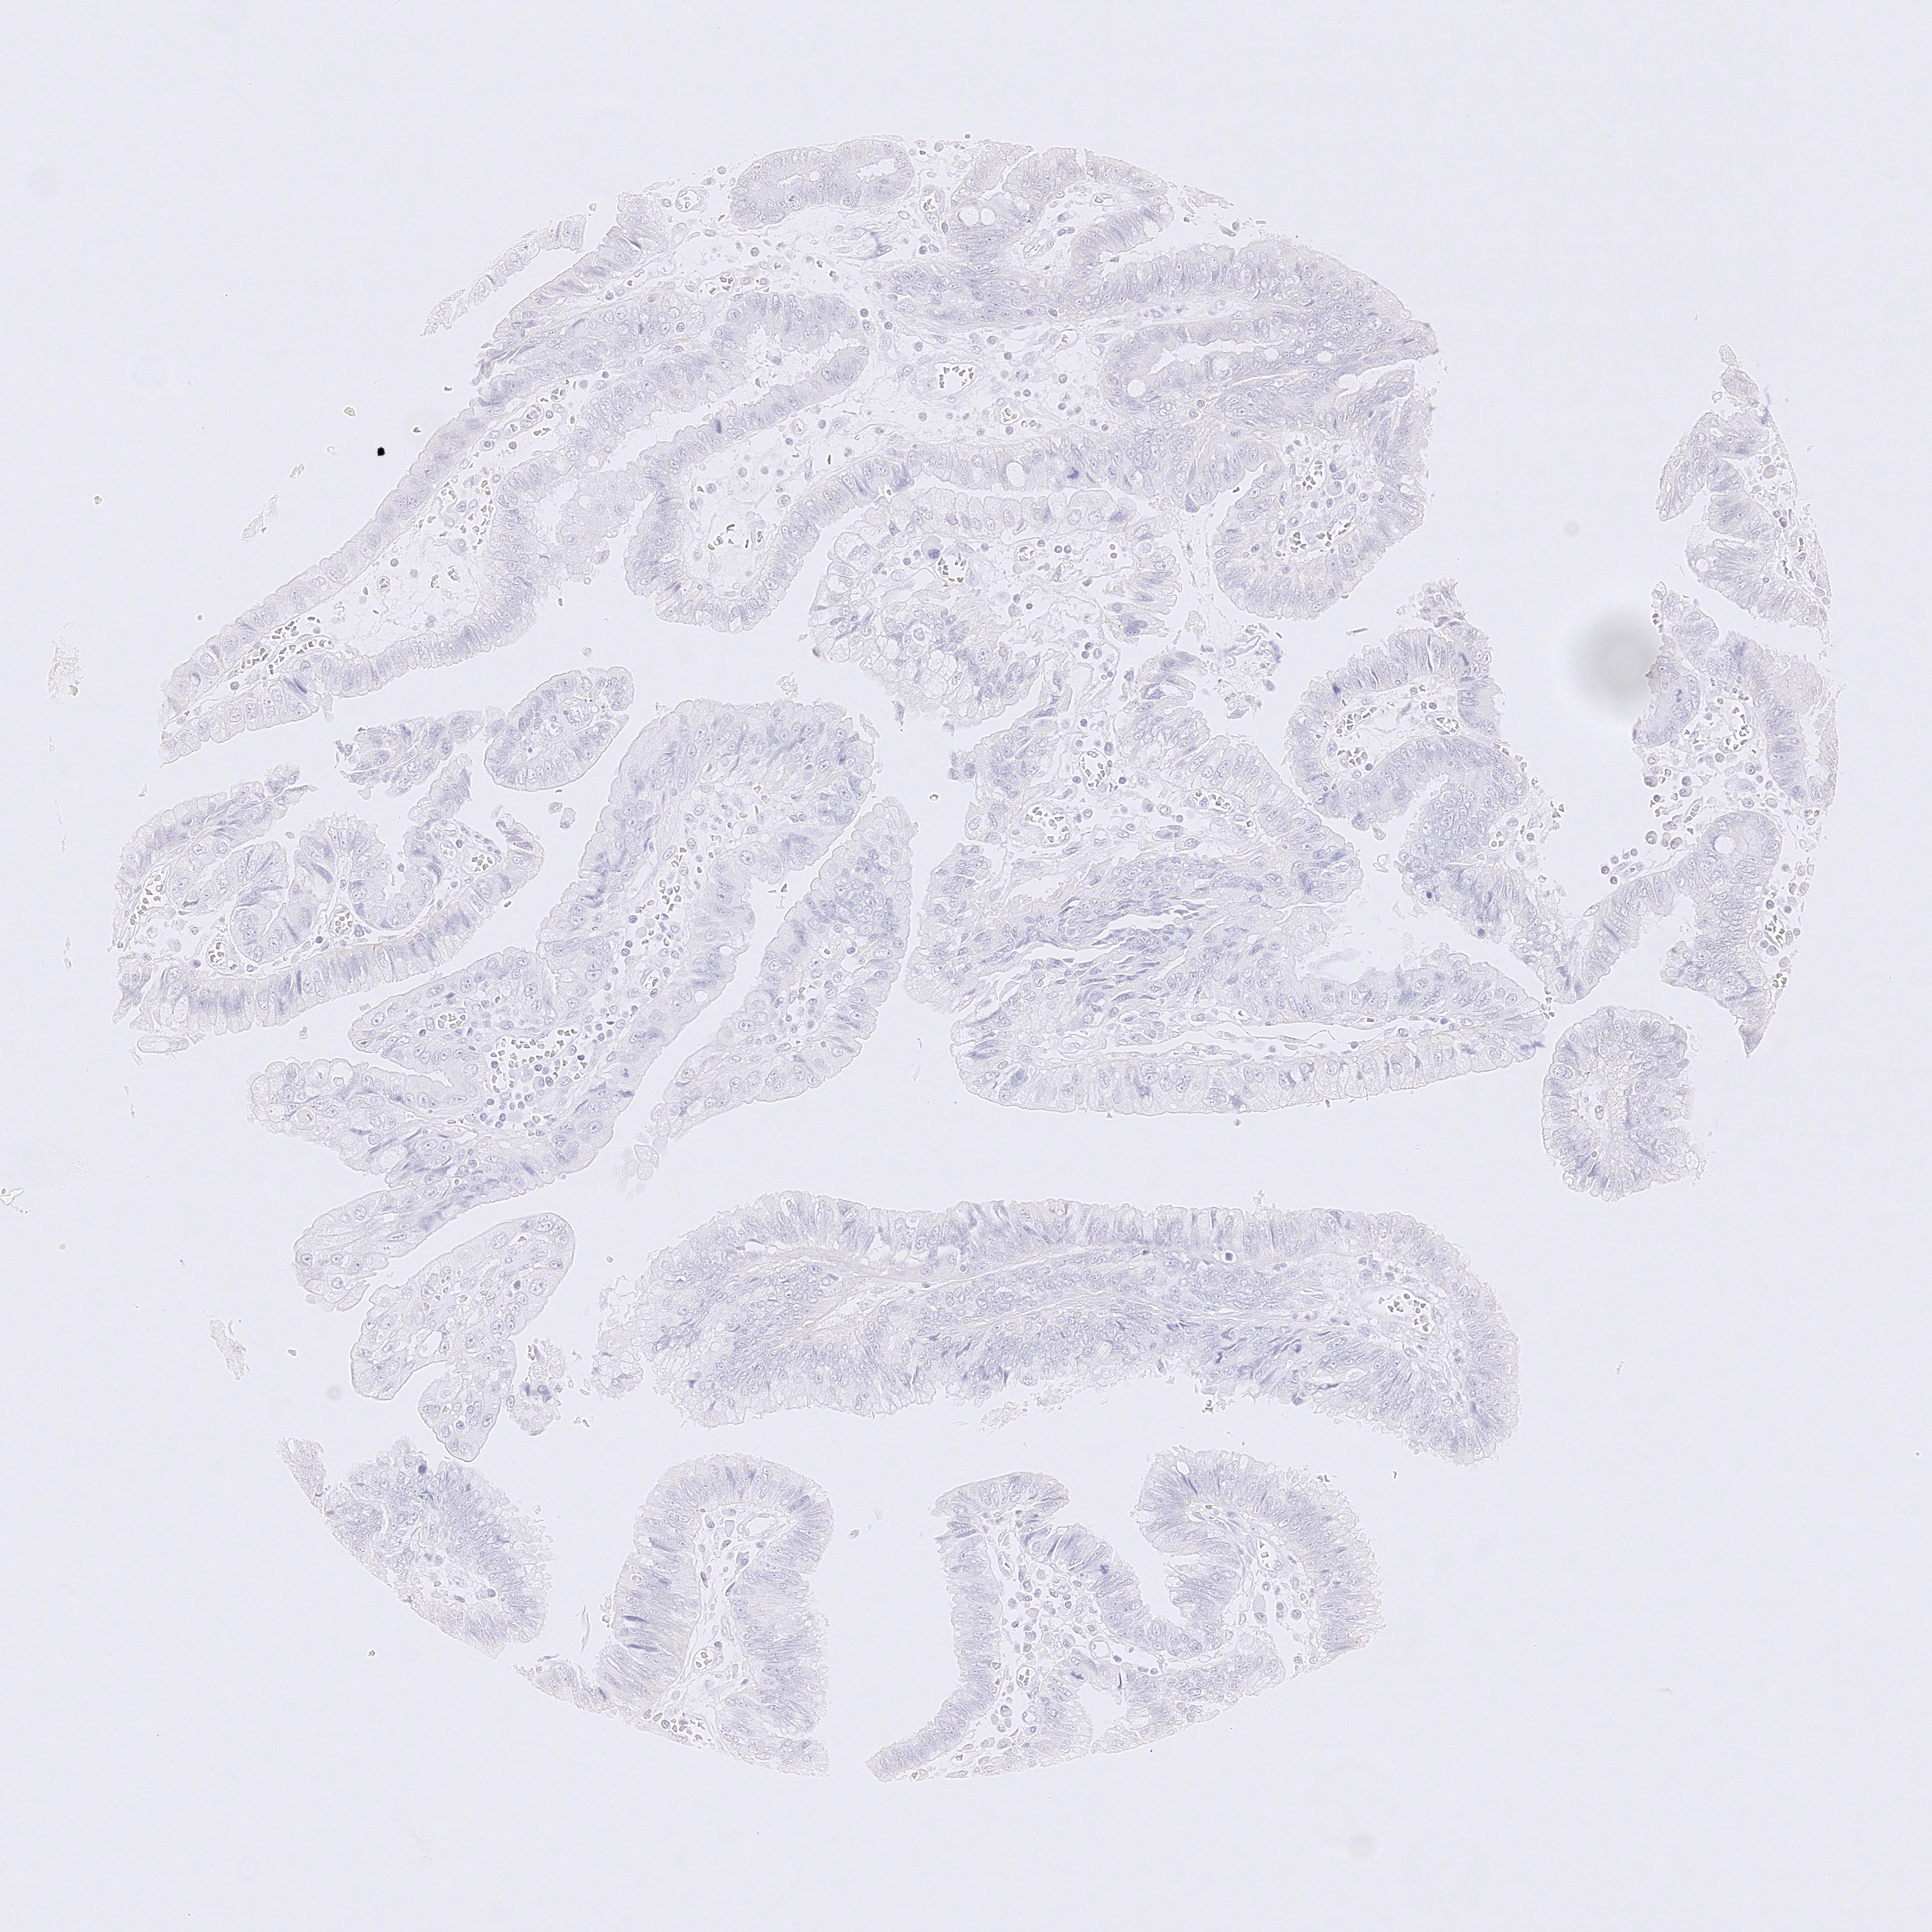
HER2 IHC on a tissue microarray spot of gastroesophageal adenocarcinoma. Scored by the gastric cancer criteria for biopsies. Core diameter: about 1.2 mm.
Negative for HER2 by immunohistochemistry (score 0).